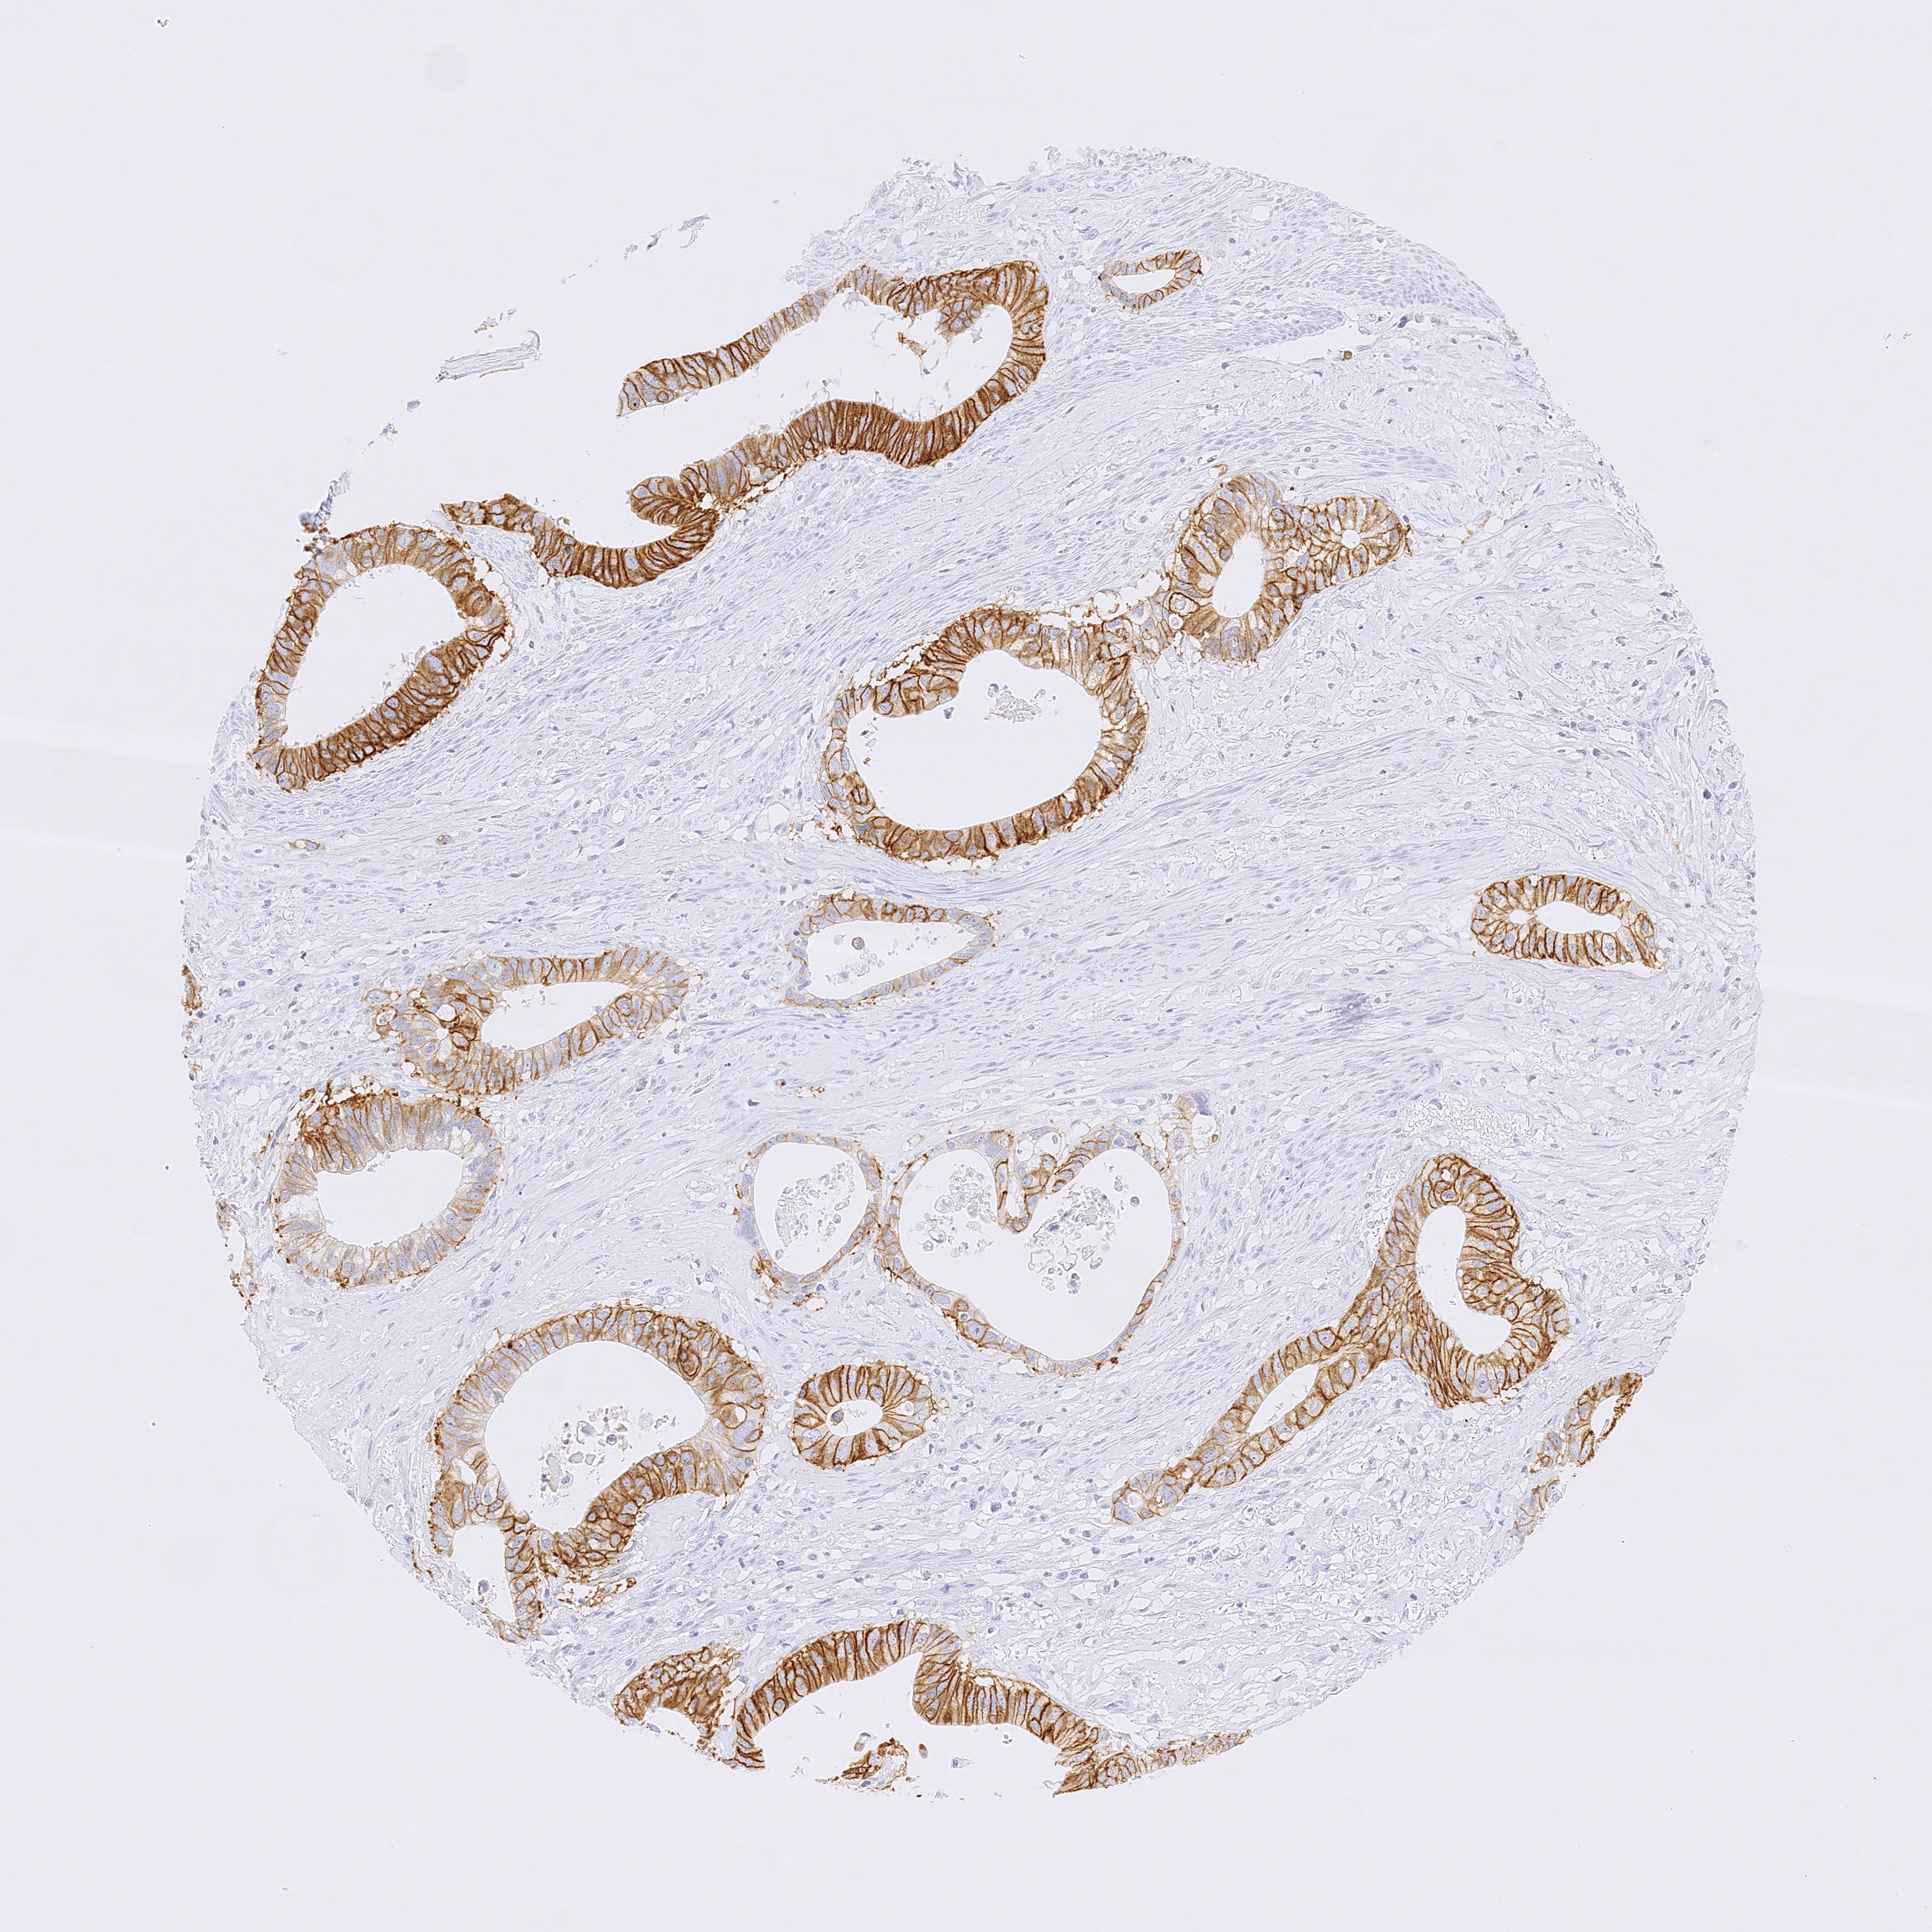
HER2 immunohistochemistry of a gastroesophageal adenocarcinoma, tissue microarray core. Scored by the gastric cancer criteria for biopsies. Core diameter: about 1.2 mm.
IHC score: 3+
Interpretation: positive